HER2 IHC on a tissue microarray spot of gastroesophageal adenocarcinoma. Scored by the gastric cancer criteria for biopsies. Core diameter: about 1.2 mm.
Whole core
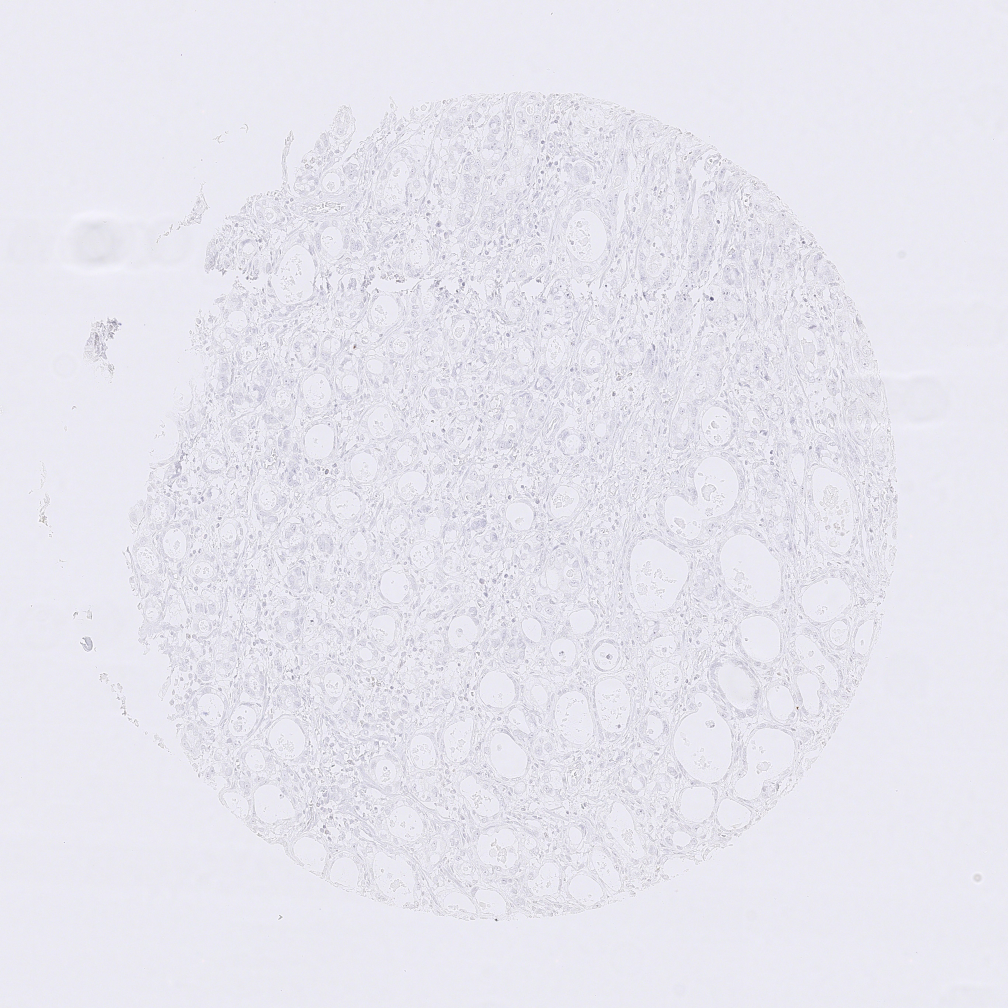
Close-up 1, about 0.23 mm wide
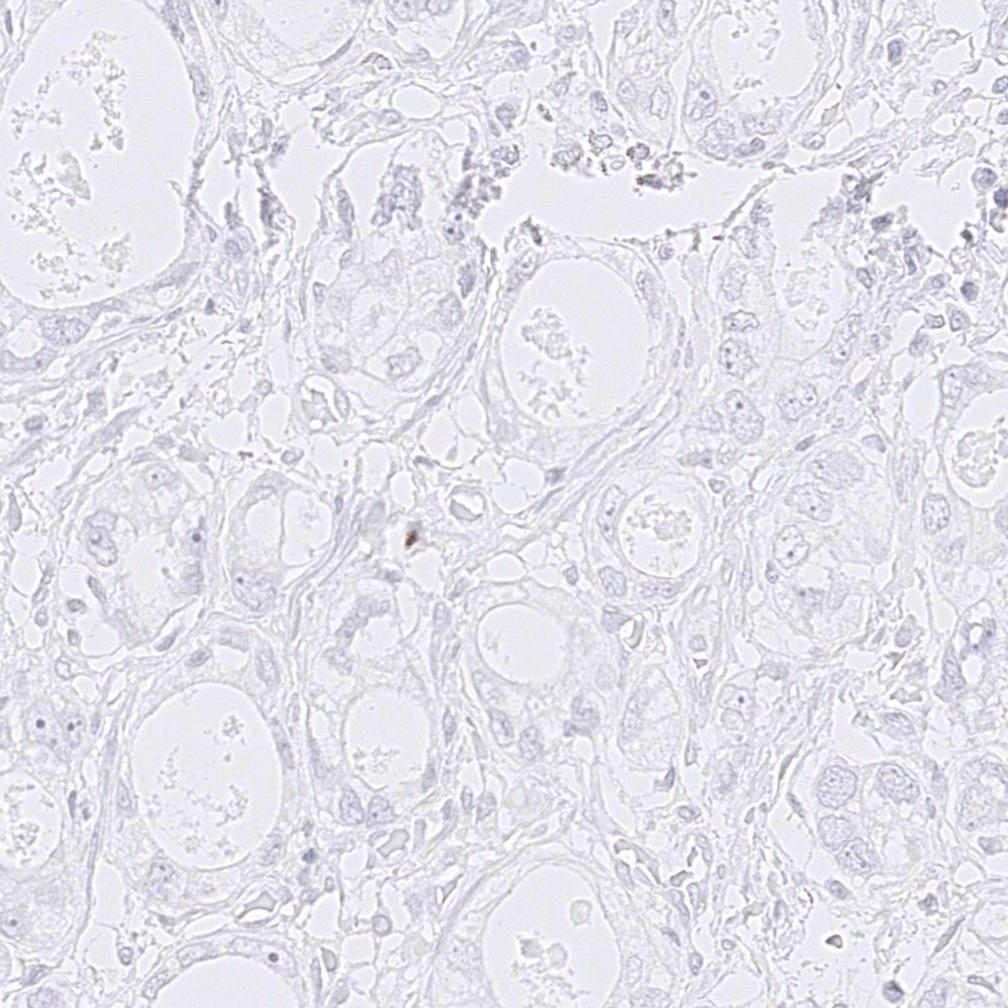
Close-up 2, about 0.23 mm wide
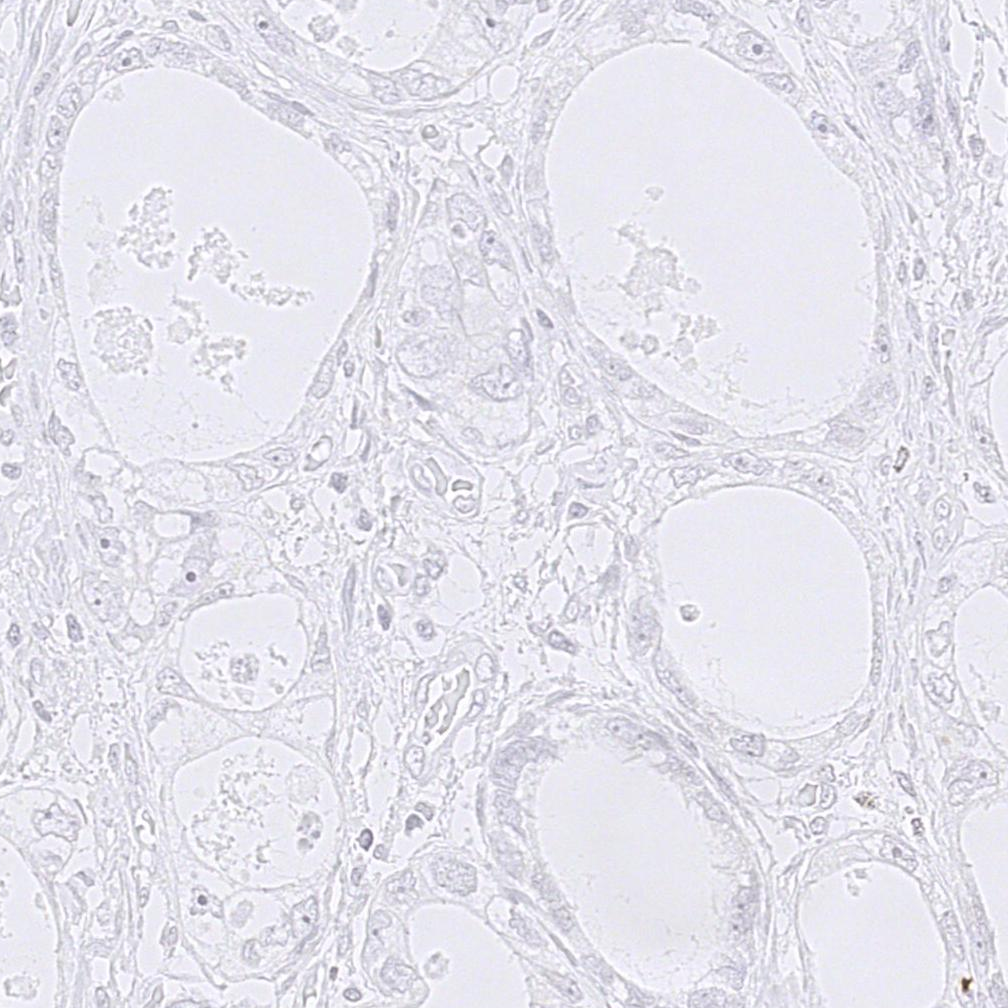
Score 0, which is negative.